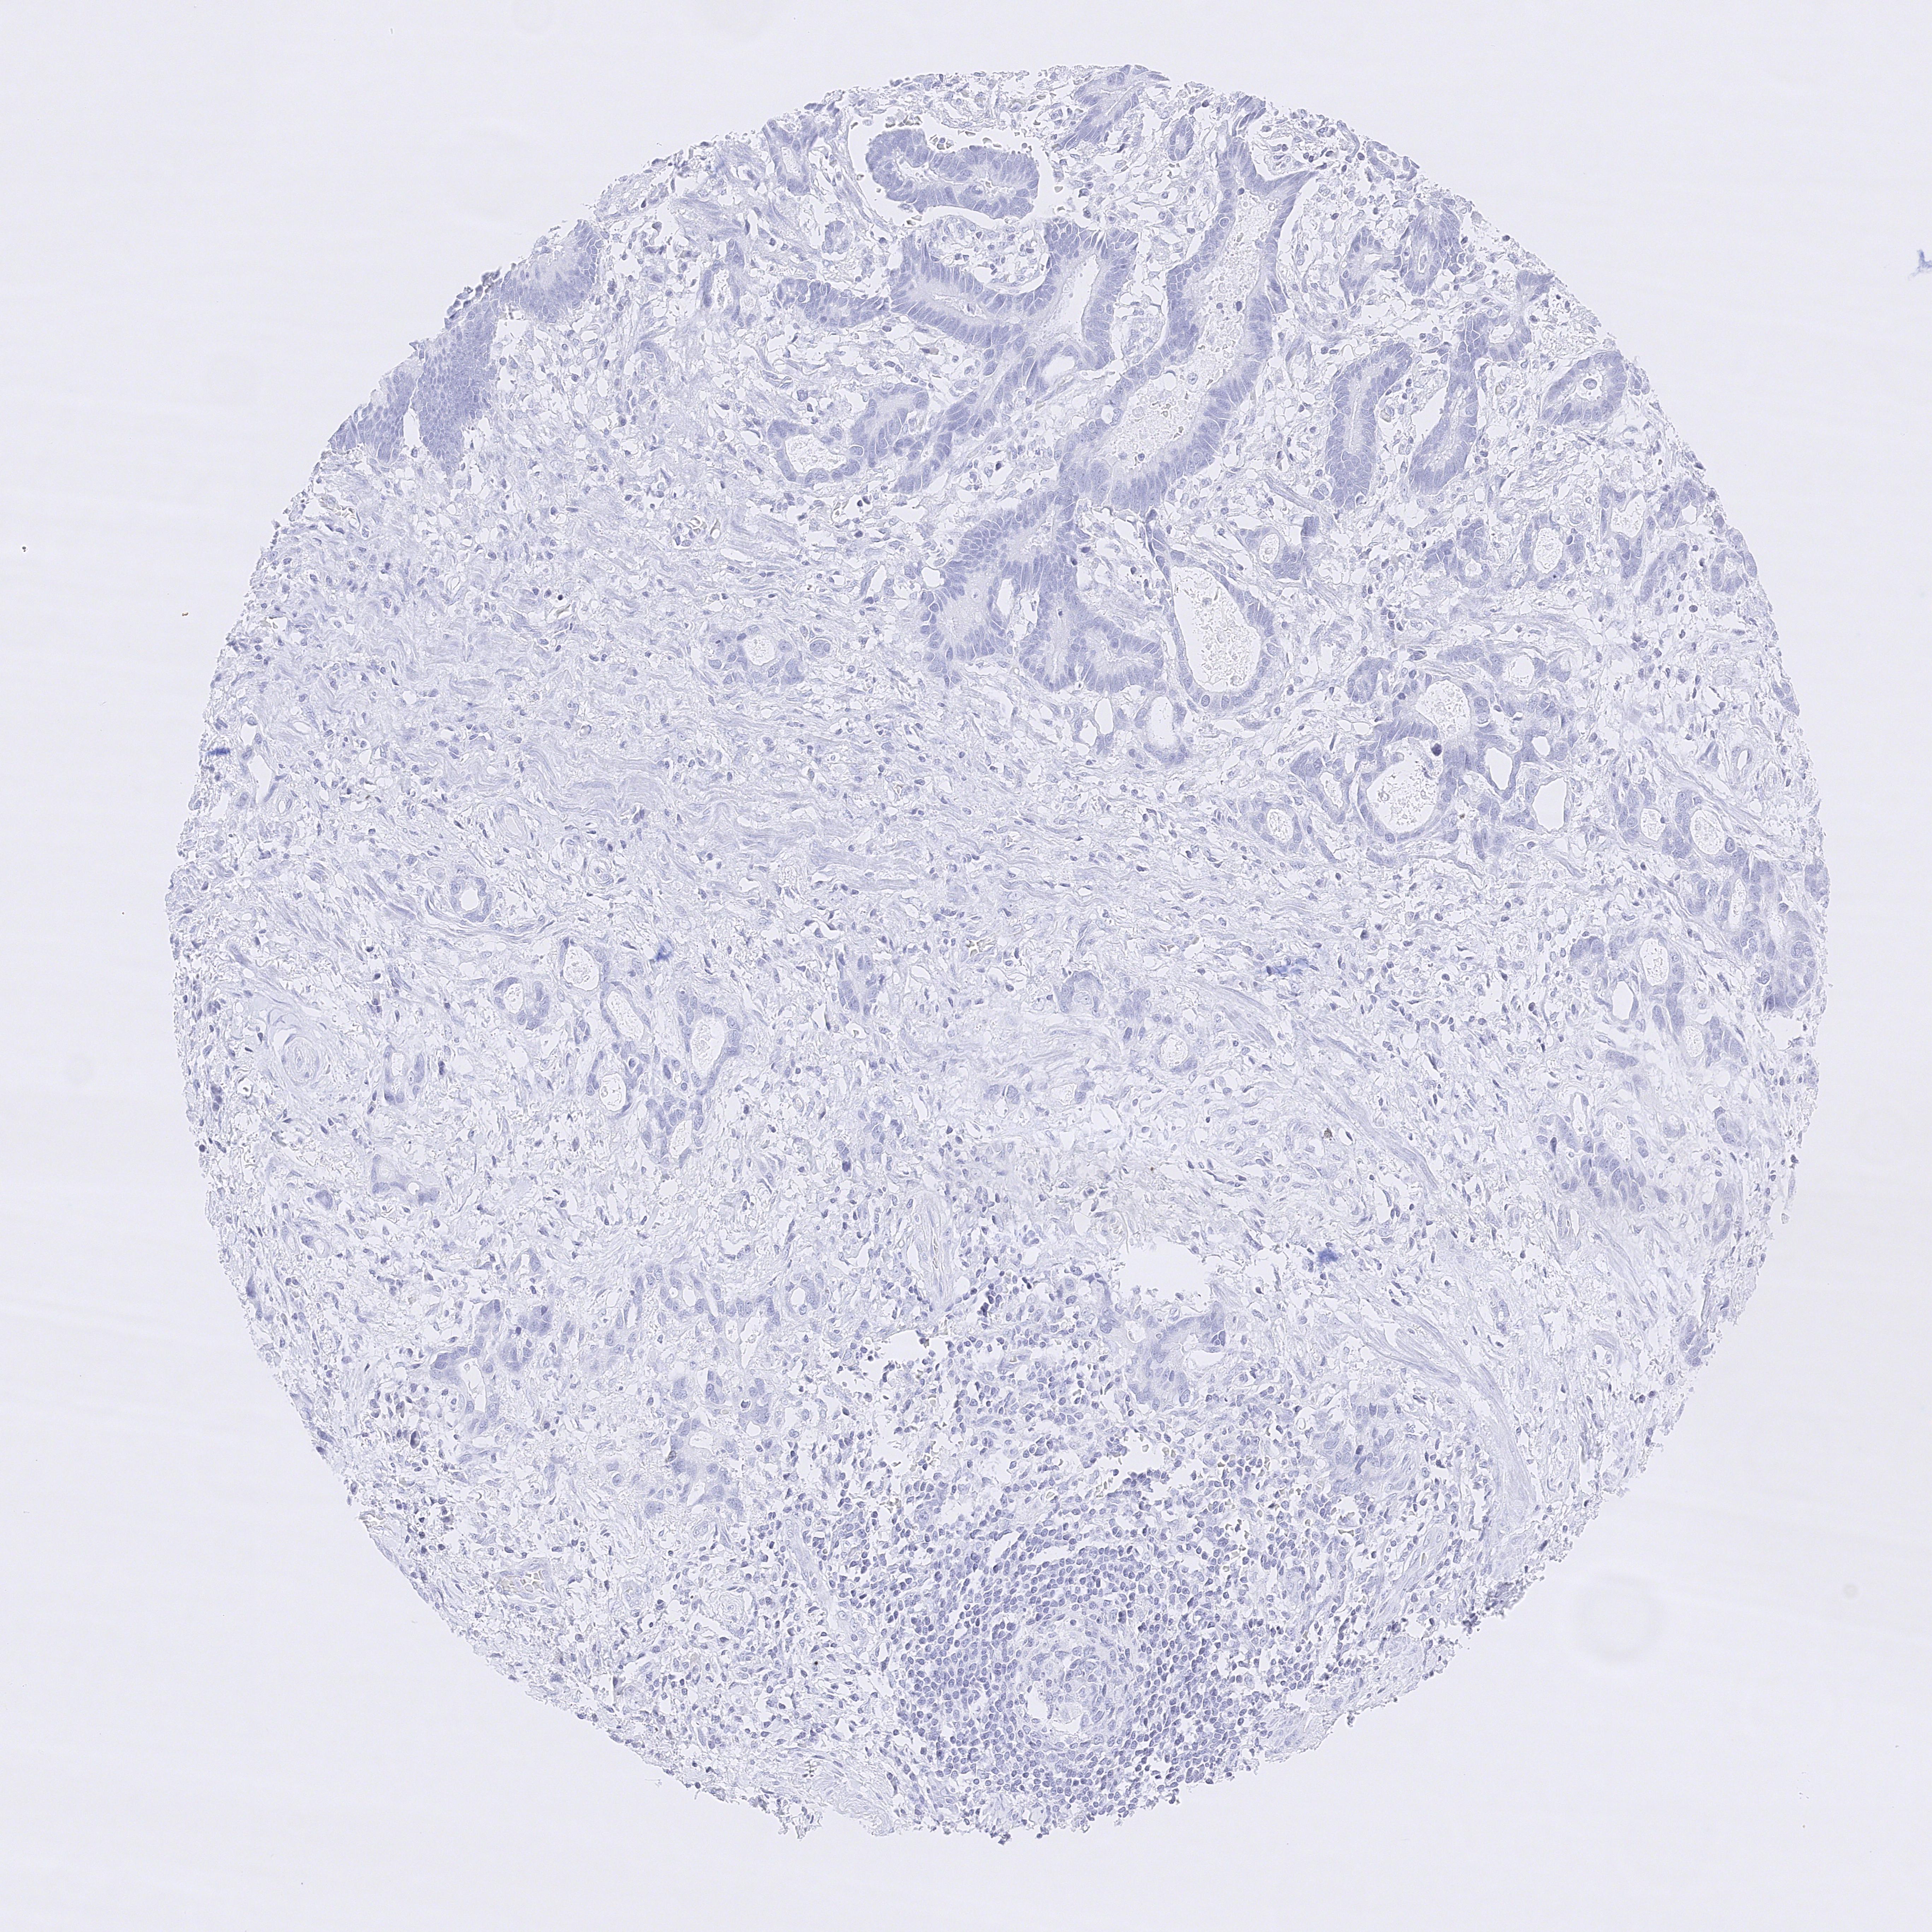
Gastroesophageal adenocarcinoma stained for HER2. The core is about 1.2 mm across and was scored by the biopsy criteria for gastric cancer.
IHC score: 0
Interpretation: negative